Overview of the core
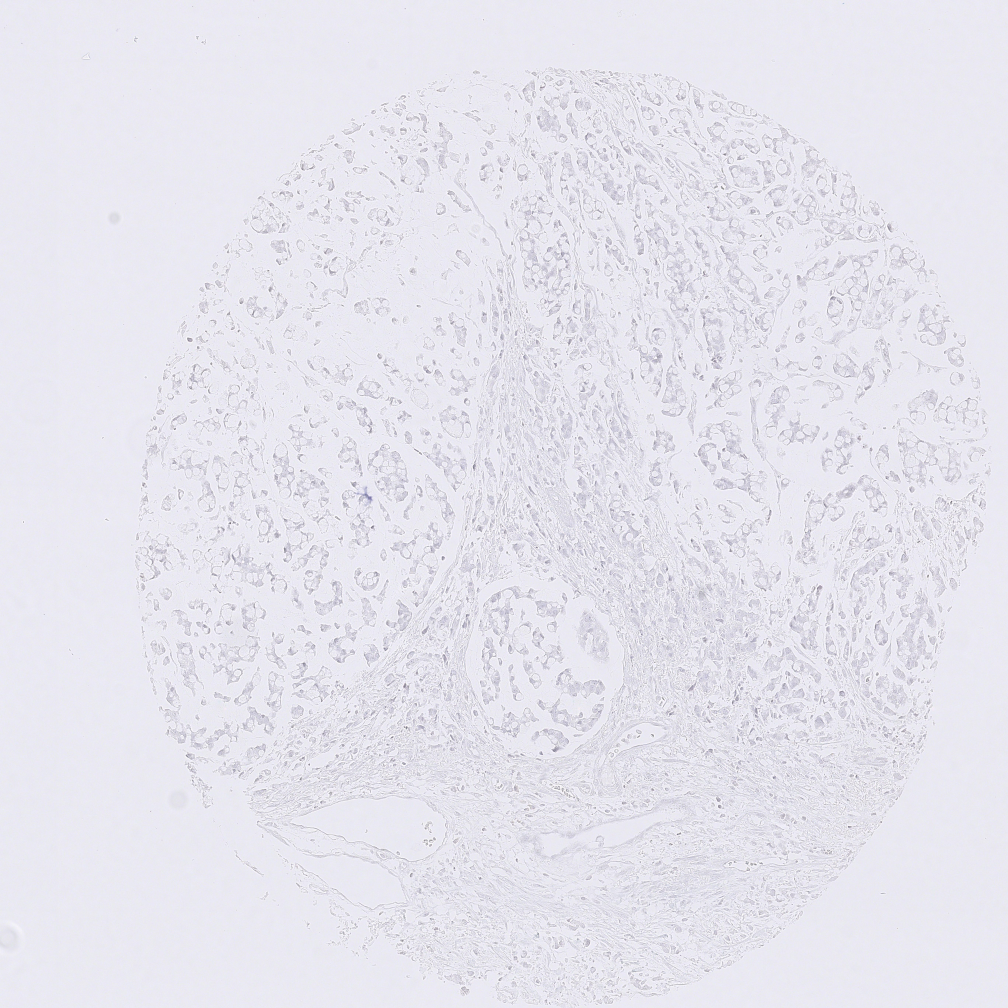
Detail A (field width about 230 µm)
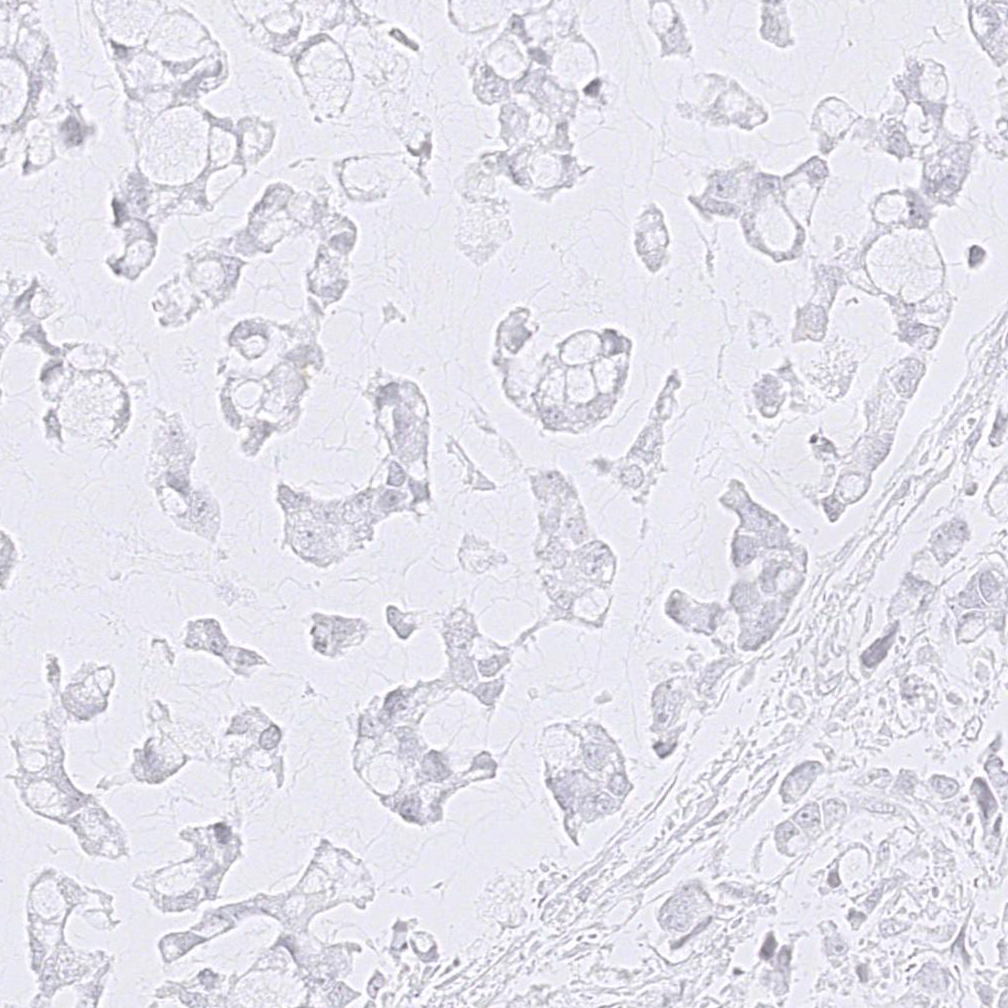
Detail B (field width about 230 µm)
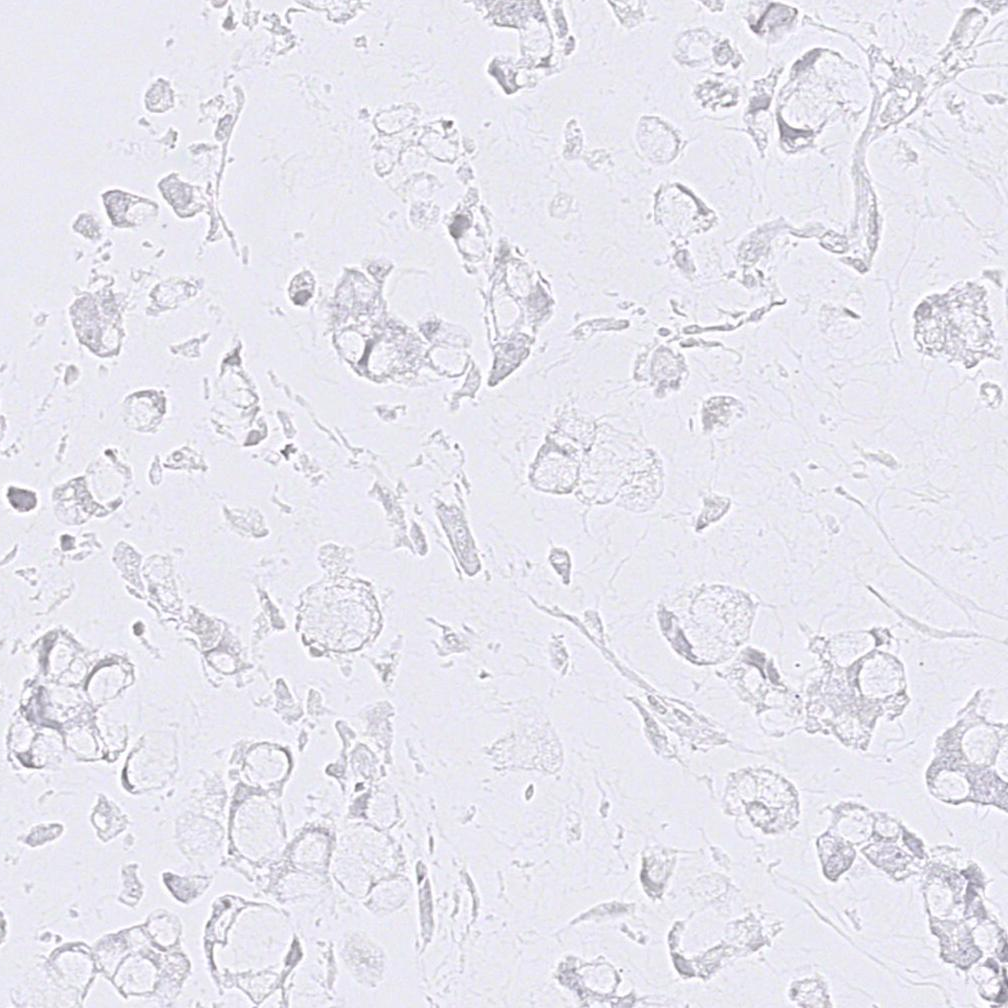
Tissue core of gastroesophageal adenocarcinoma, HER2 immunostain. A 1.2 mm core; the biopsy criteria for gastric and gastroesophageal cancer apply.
IHC score: 0
Interpretation: negative